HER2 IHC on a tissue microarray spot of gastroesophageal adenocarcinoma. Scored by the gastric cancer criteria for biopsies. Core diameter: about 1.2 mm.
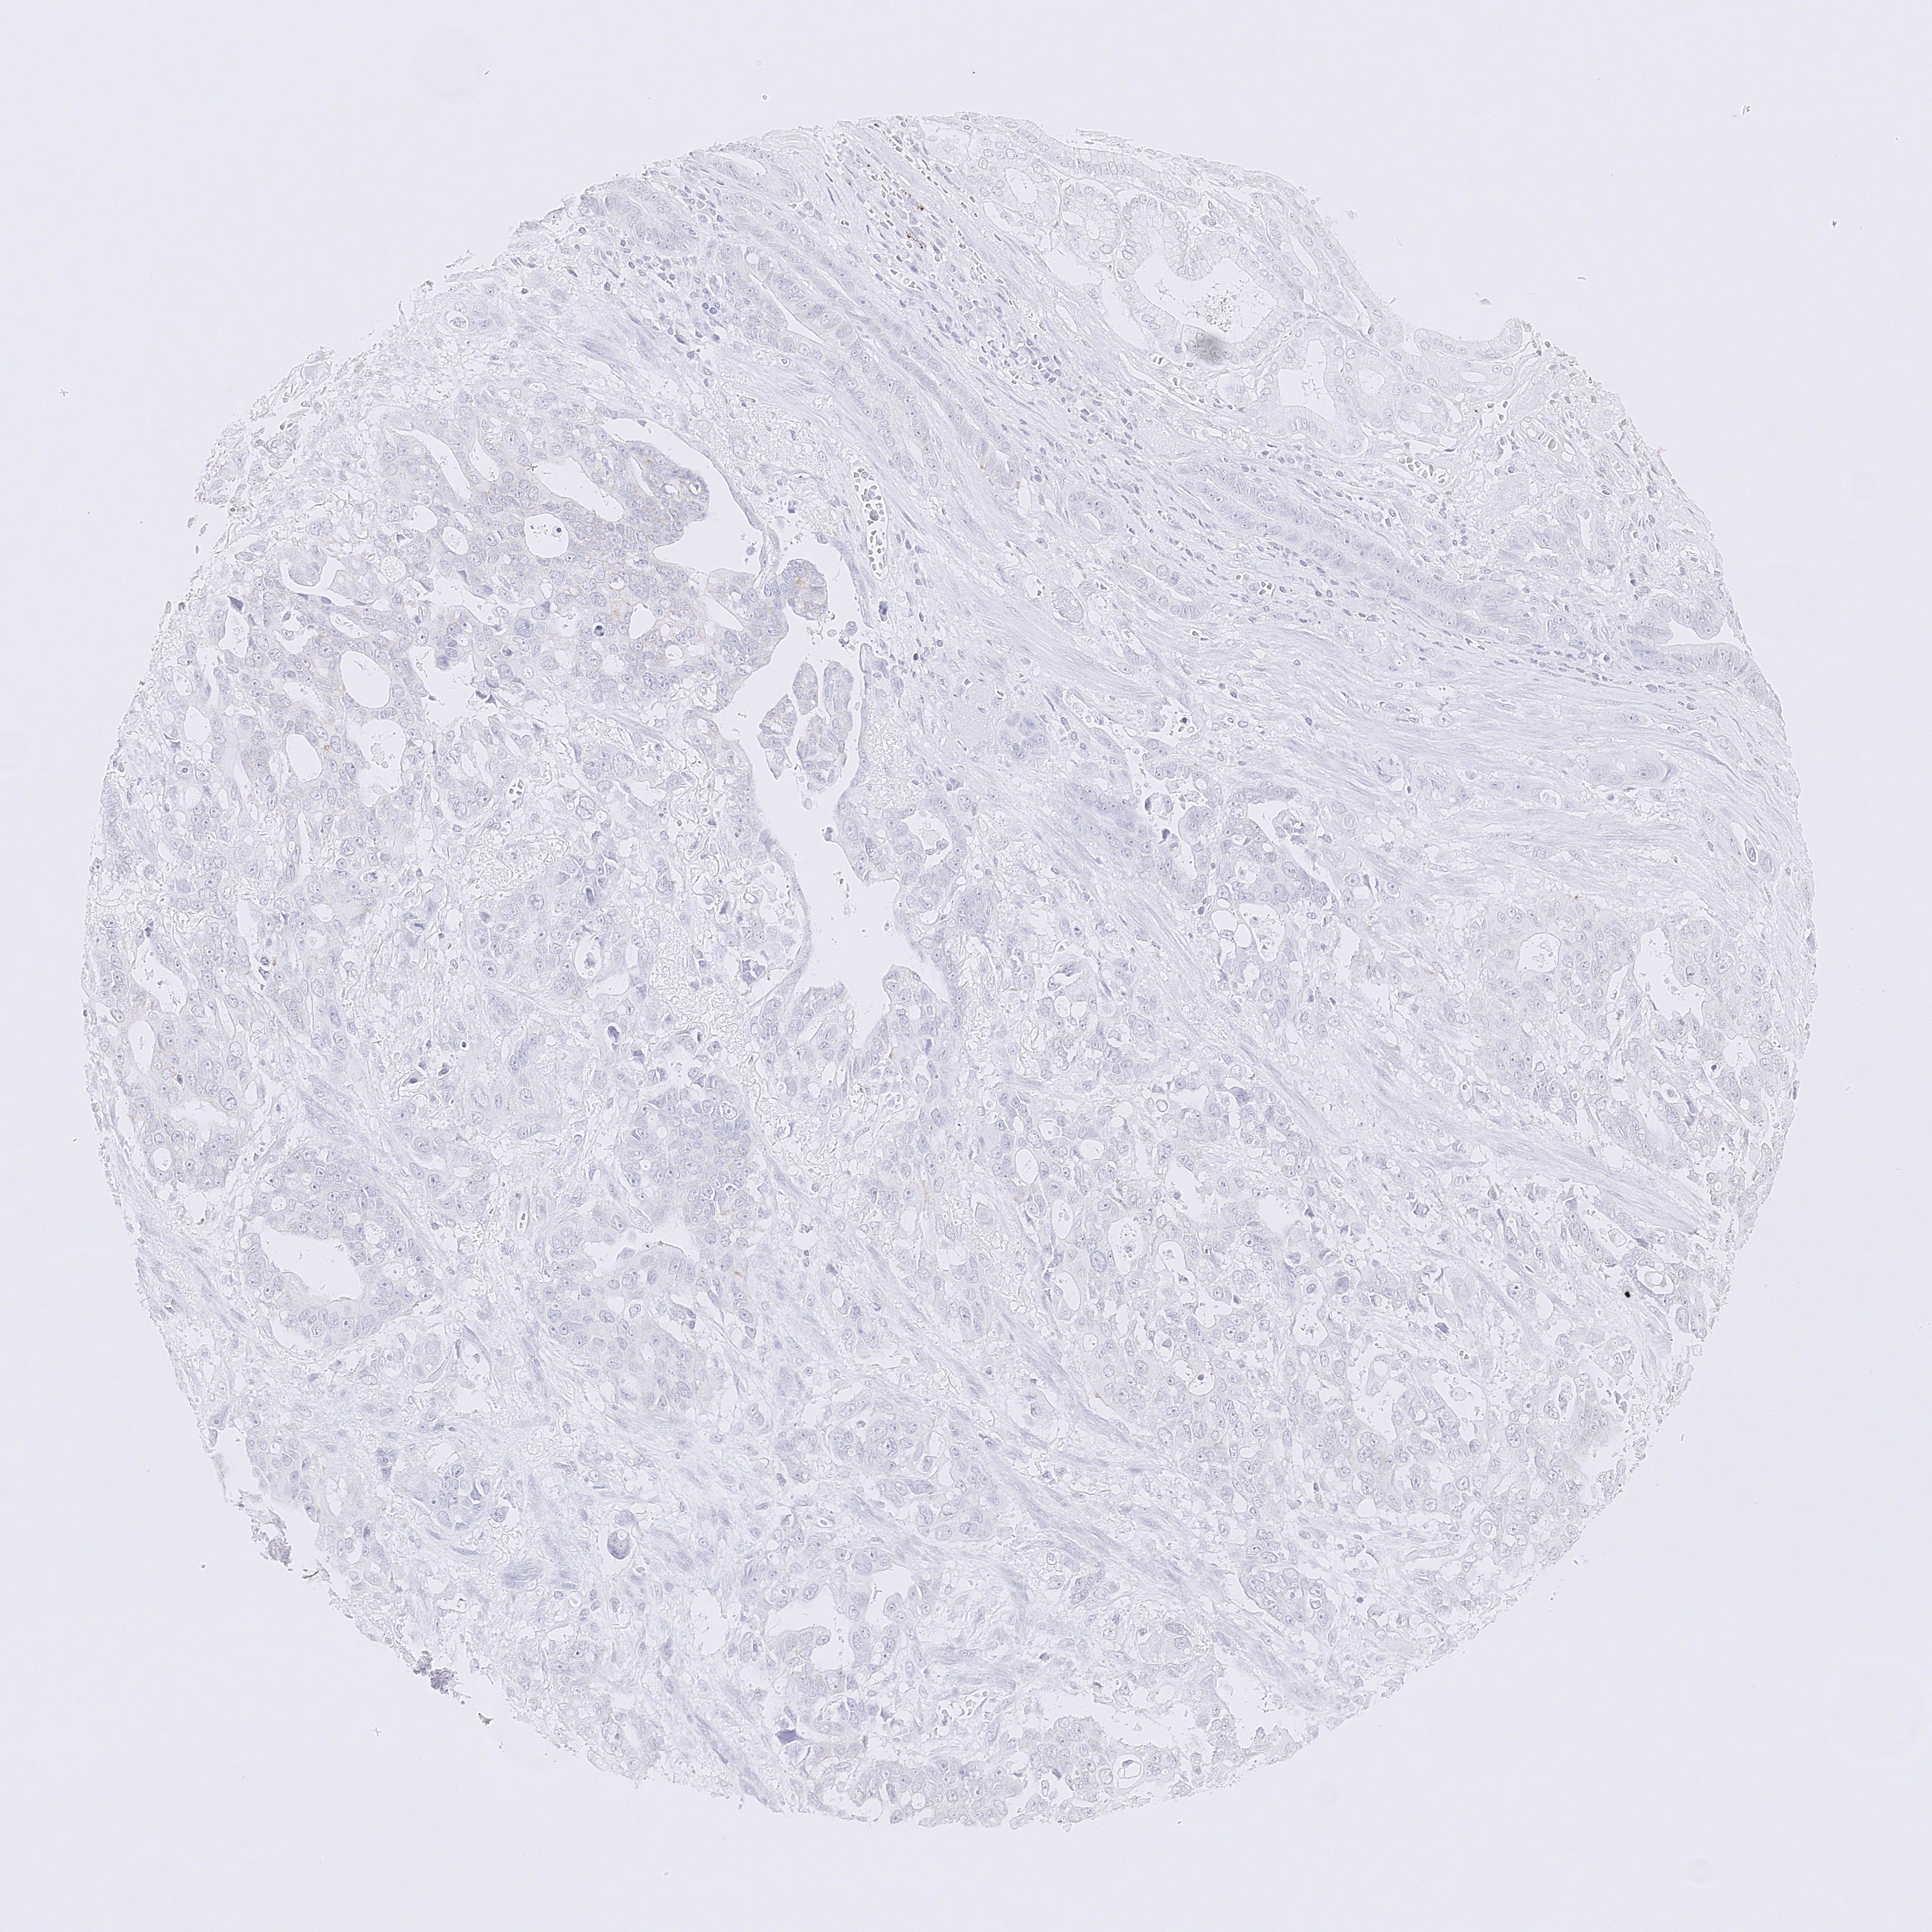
{"her2_score": "0", "interpretation": "negative"}